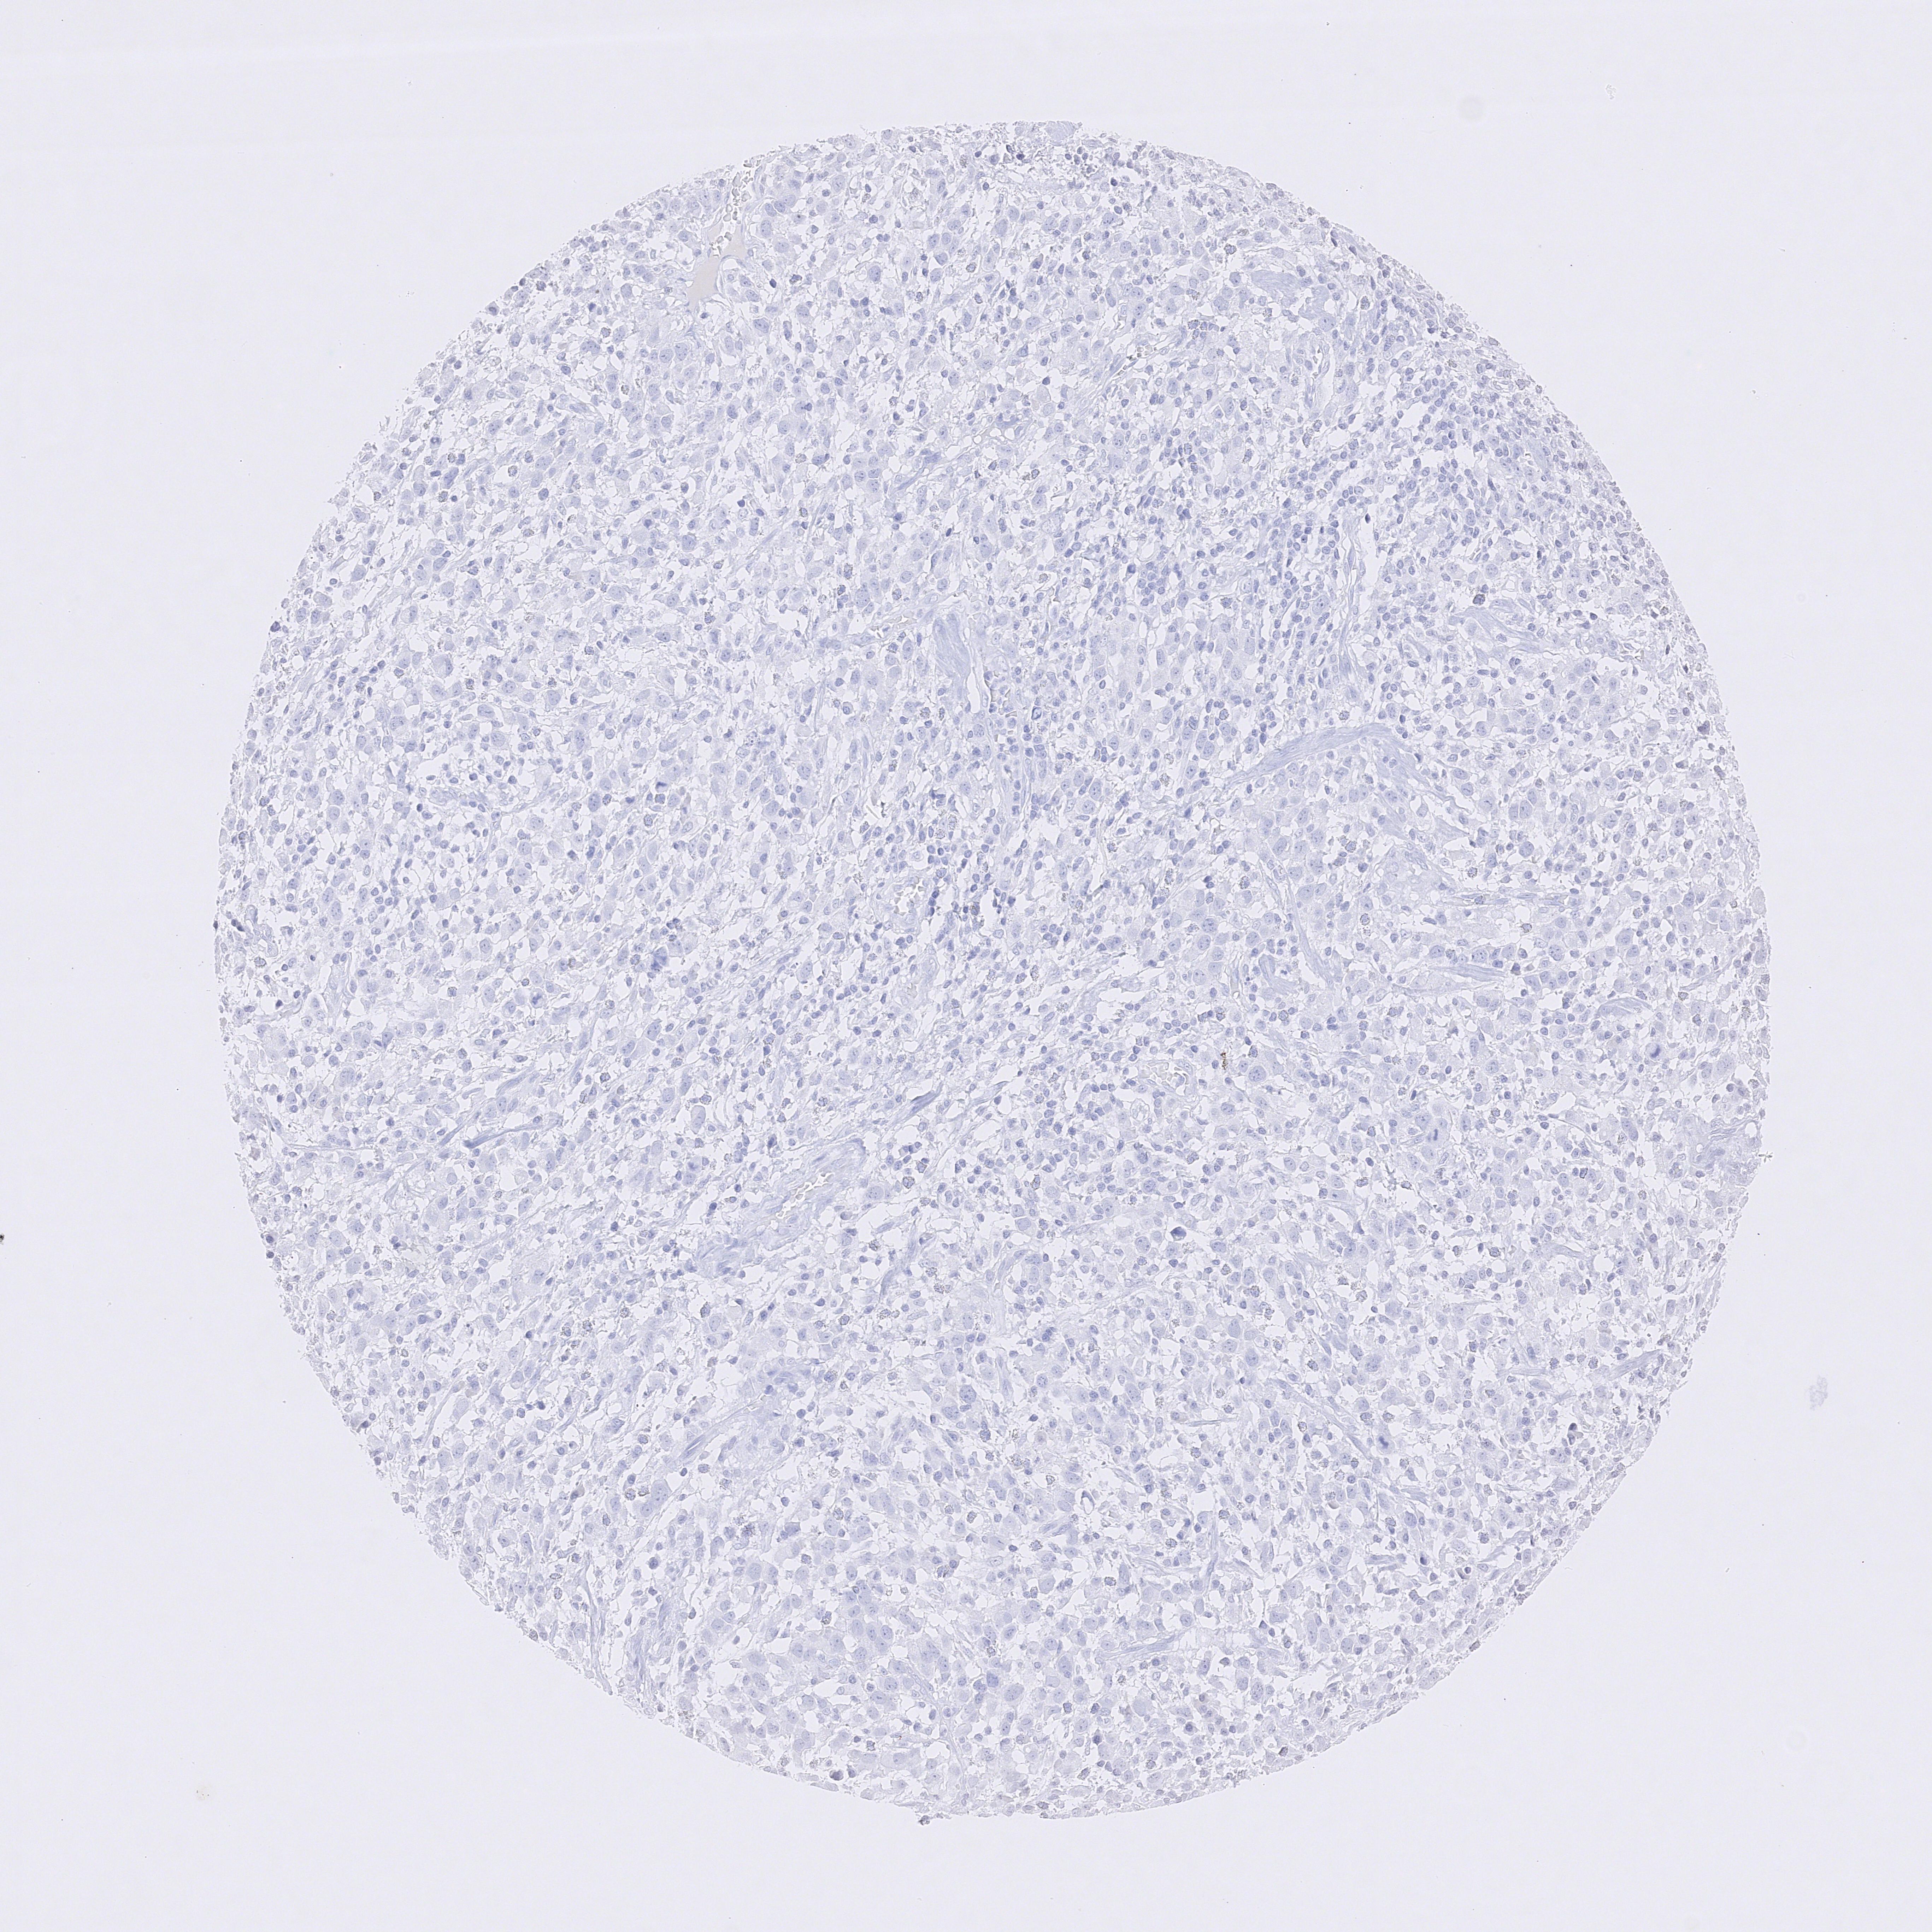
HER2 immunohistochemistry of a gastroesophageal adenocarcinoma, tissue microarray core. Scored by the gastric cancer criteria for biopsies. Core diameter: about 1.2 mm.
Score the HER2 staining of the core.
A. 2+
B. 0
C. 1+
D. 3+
B. 0